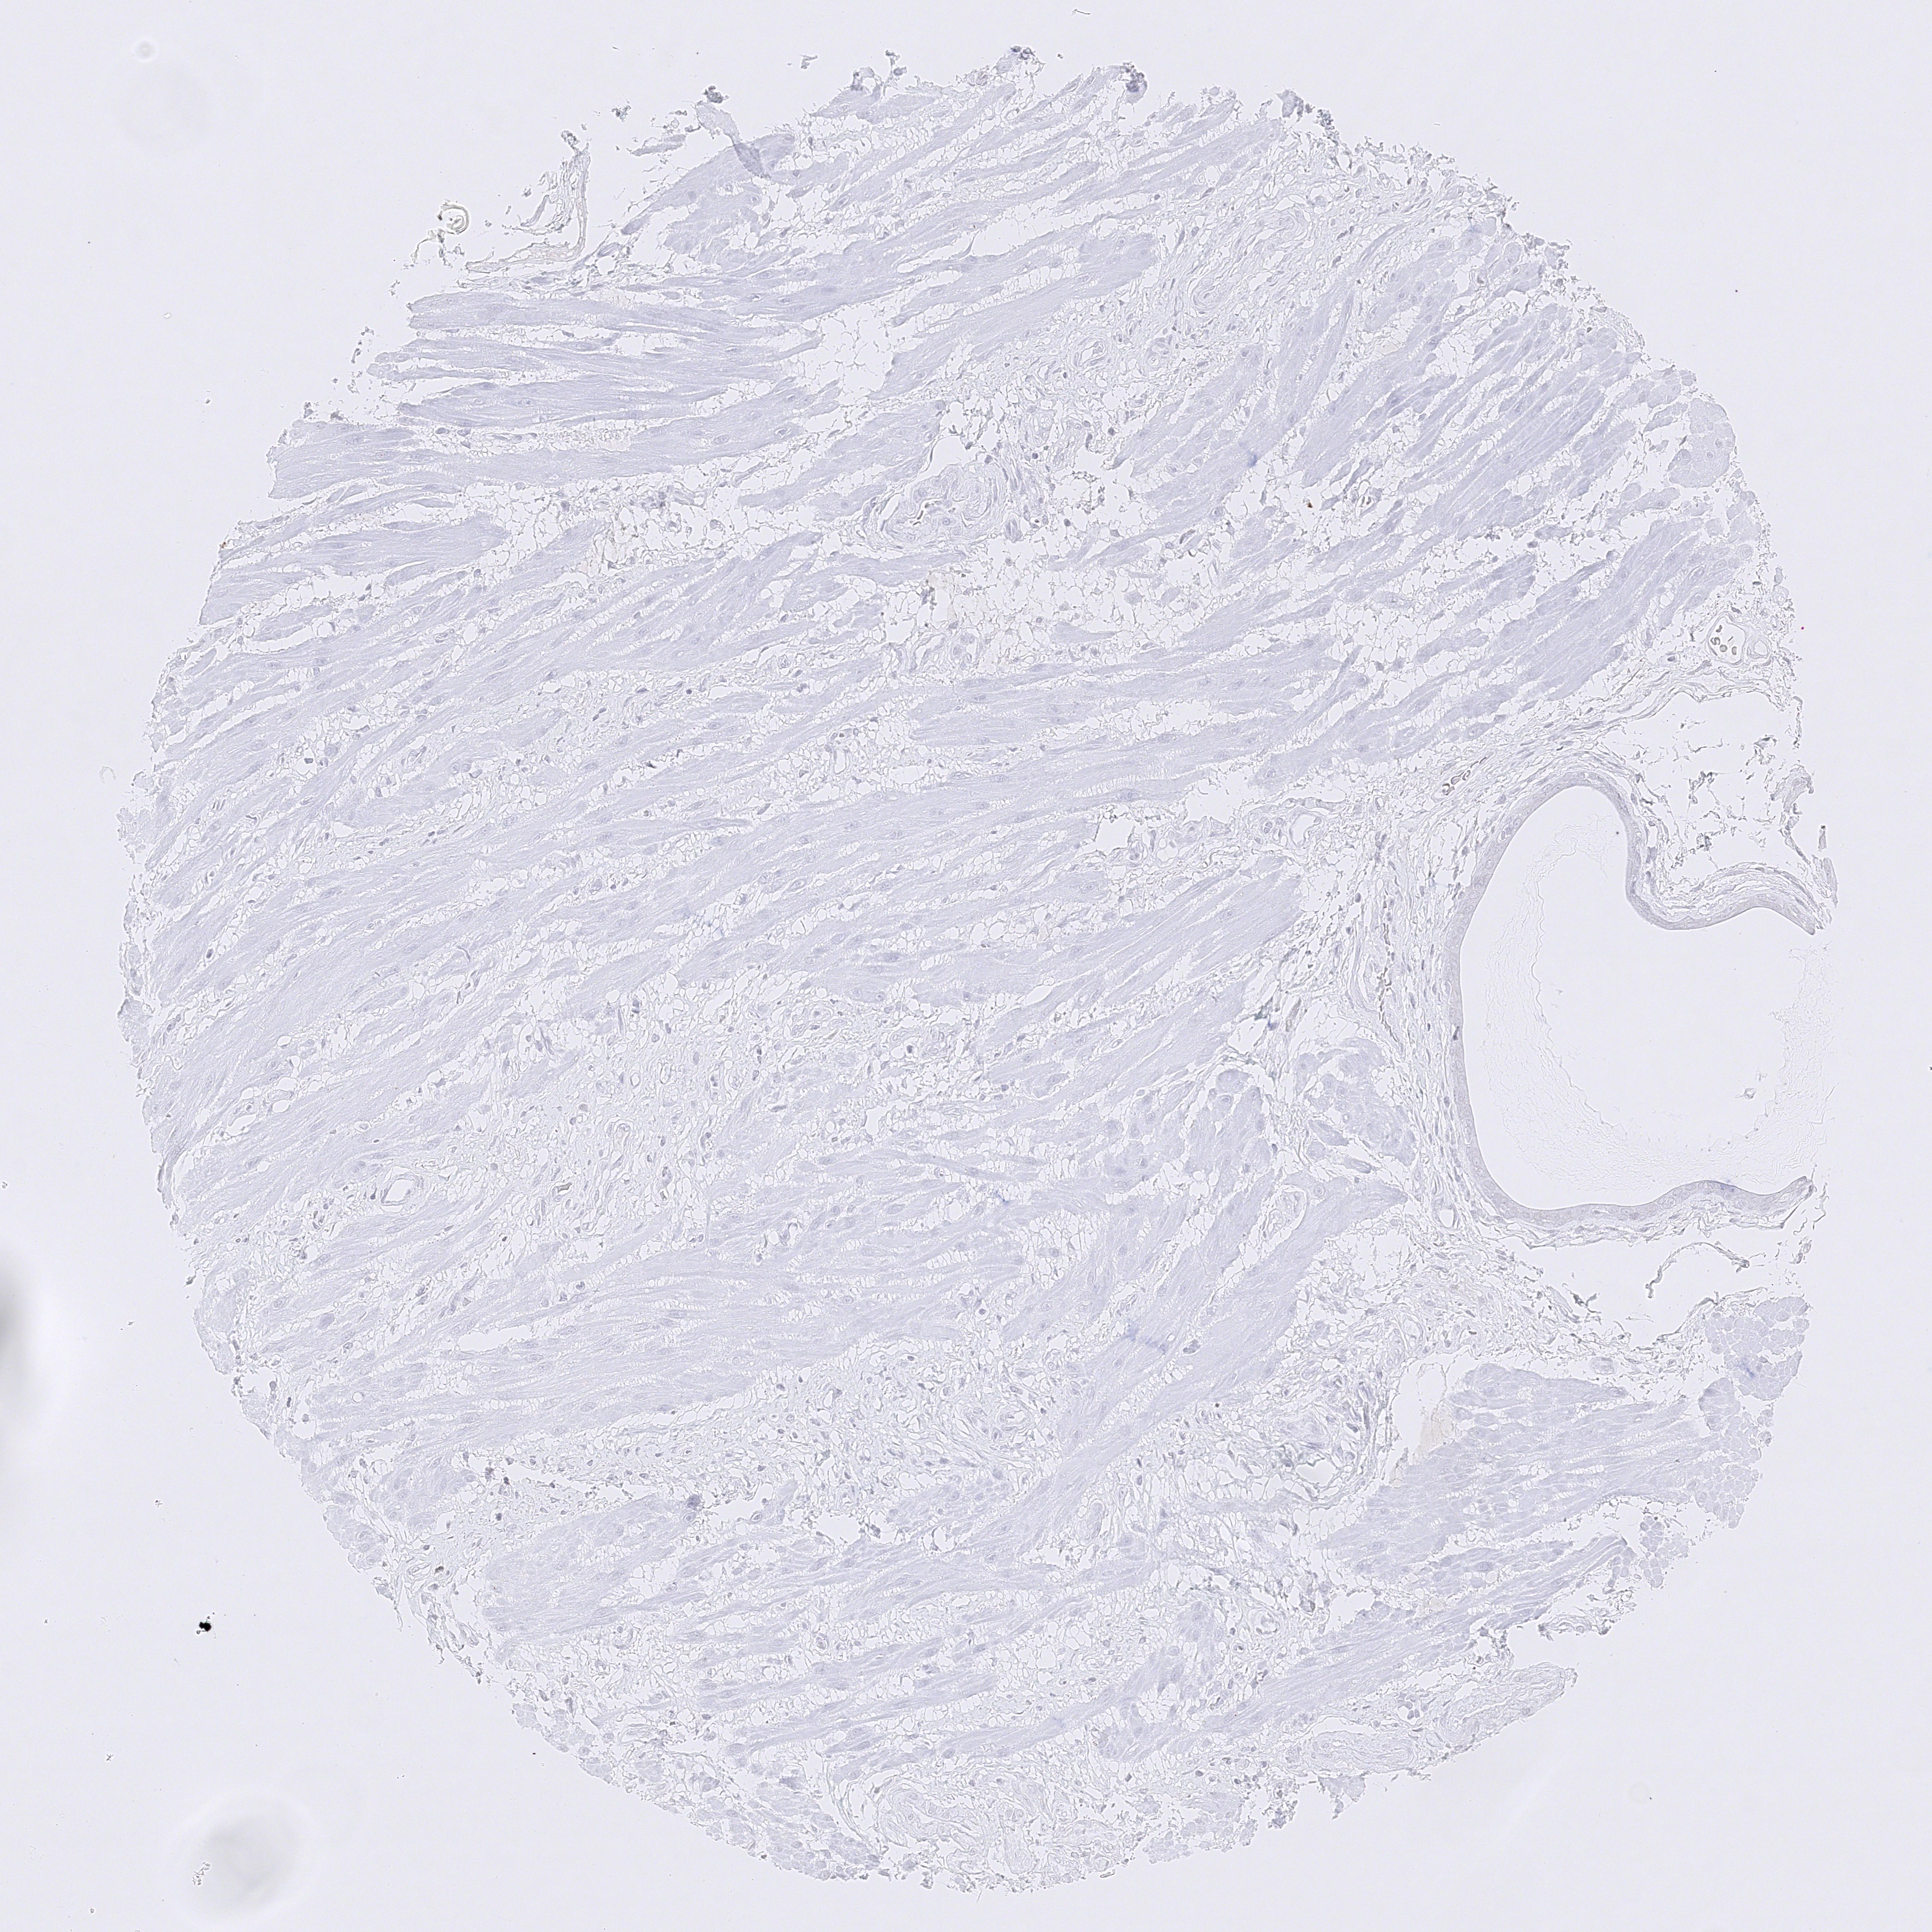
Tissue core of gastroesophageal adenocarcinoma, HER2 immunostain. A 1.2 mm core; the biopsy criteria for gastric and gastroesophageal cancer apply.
HER2 score: 0, negative. This score means no membrane staining, or staining in fewer than 5 tumor cells.